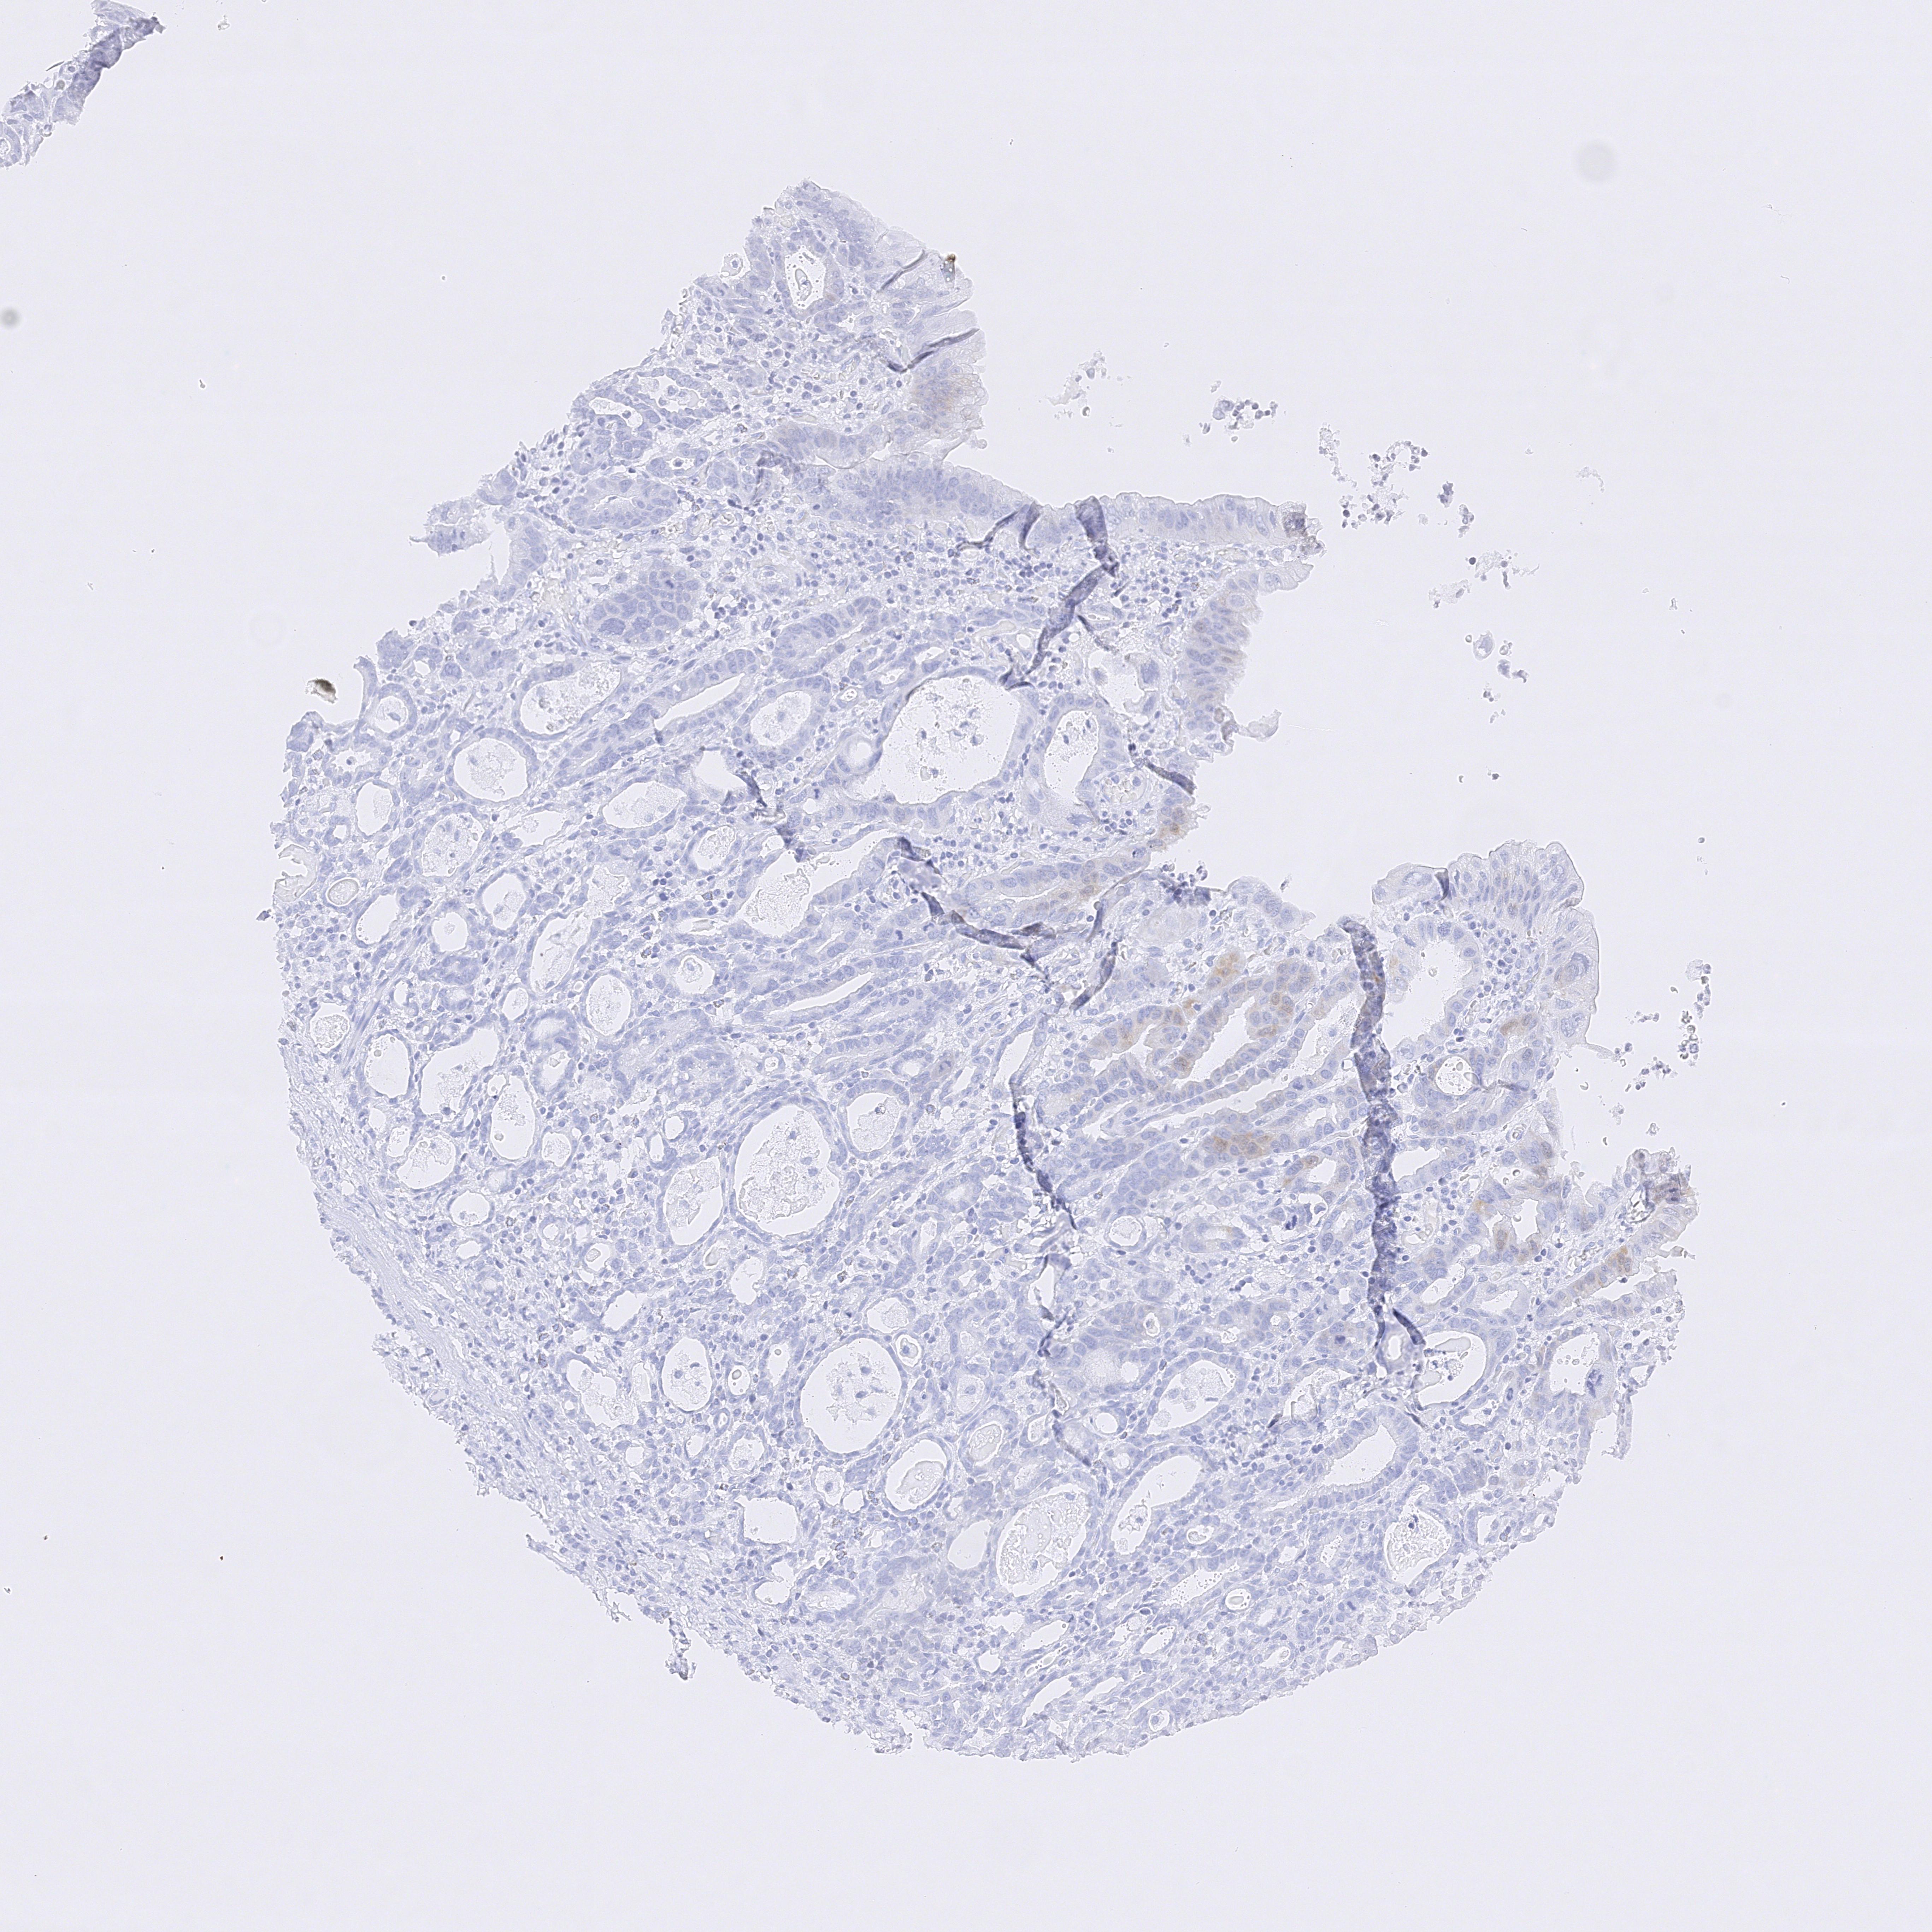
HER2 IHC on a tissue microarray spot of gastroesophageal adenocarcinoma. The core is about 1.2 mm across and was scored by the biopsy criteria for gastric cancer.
HER2 score 0, negative.